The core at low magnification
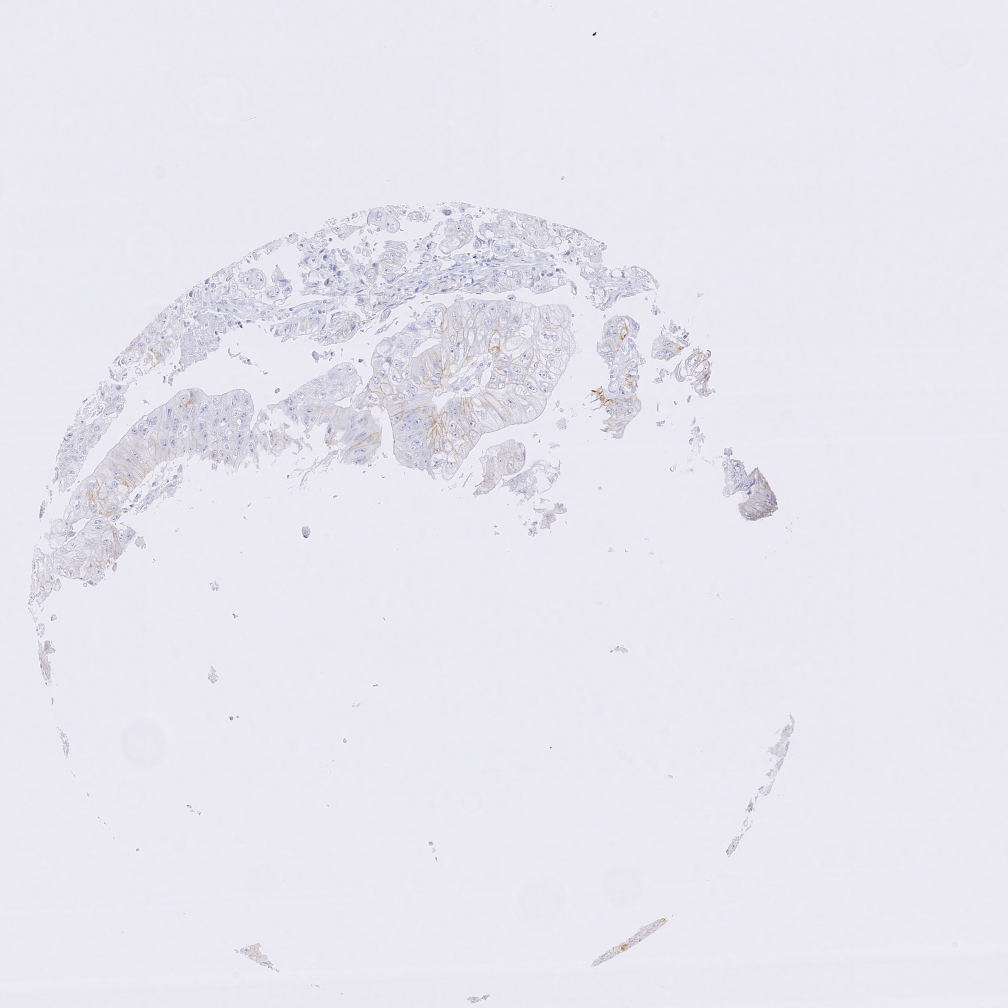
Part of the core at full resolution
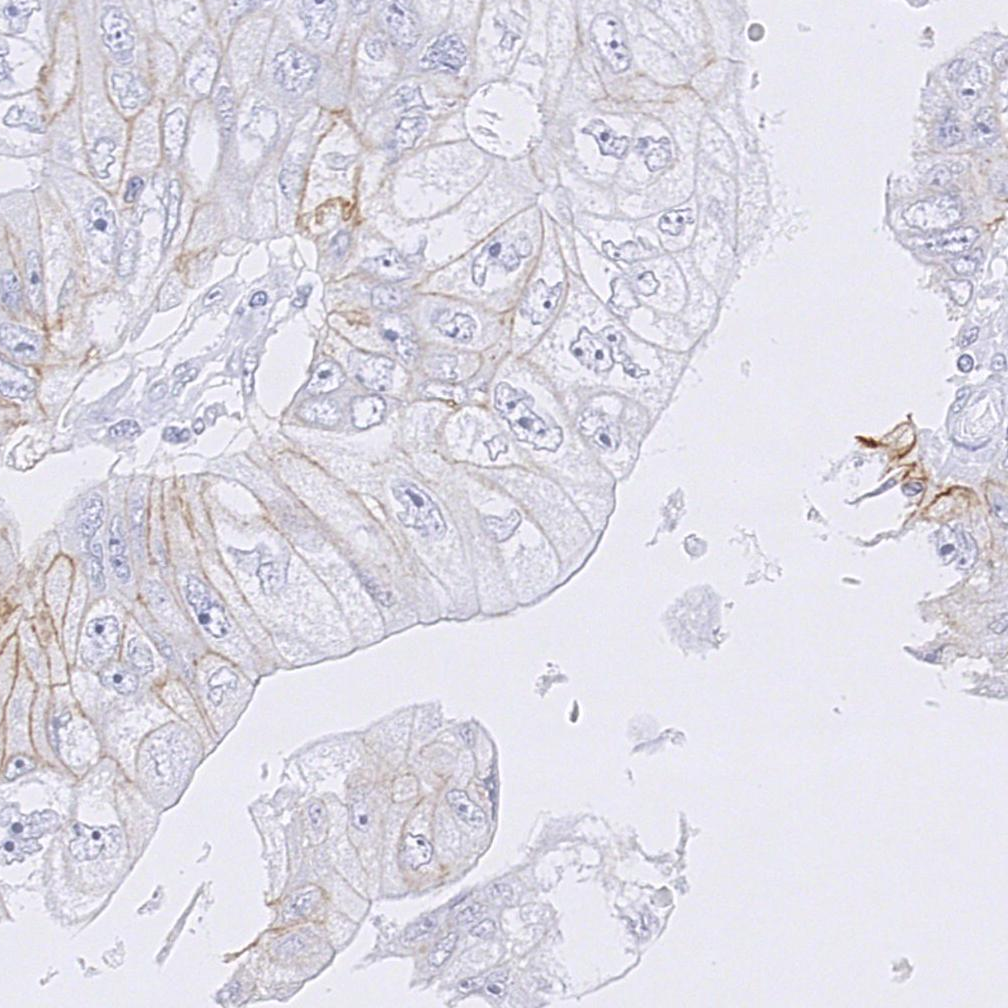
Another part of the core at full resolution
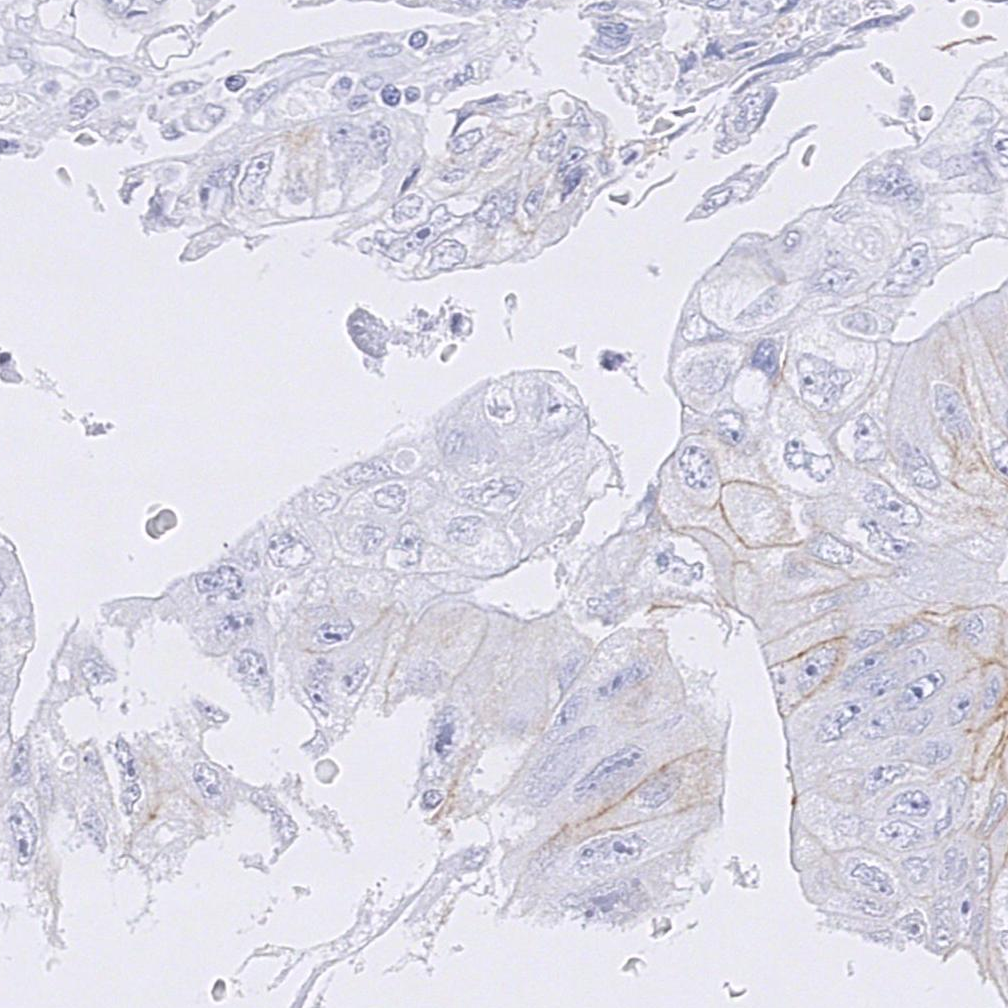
HER2 IHC on a tissue microarray spot of gastroesophageal adenocarcinoma.
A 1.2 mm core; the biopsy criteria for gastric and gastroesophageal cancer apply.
HER2 IHC score: 2+ (equivocal).
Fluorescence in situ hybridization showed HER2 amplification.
Final HER2 status: positive.